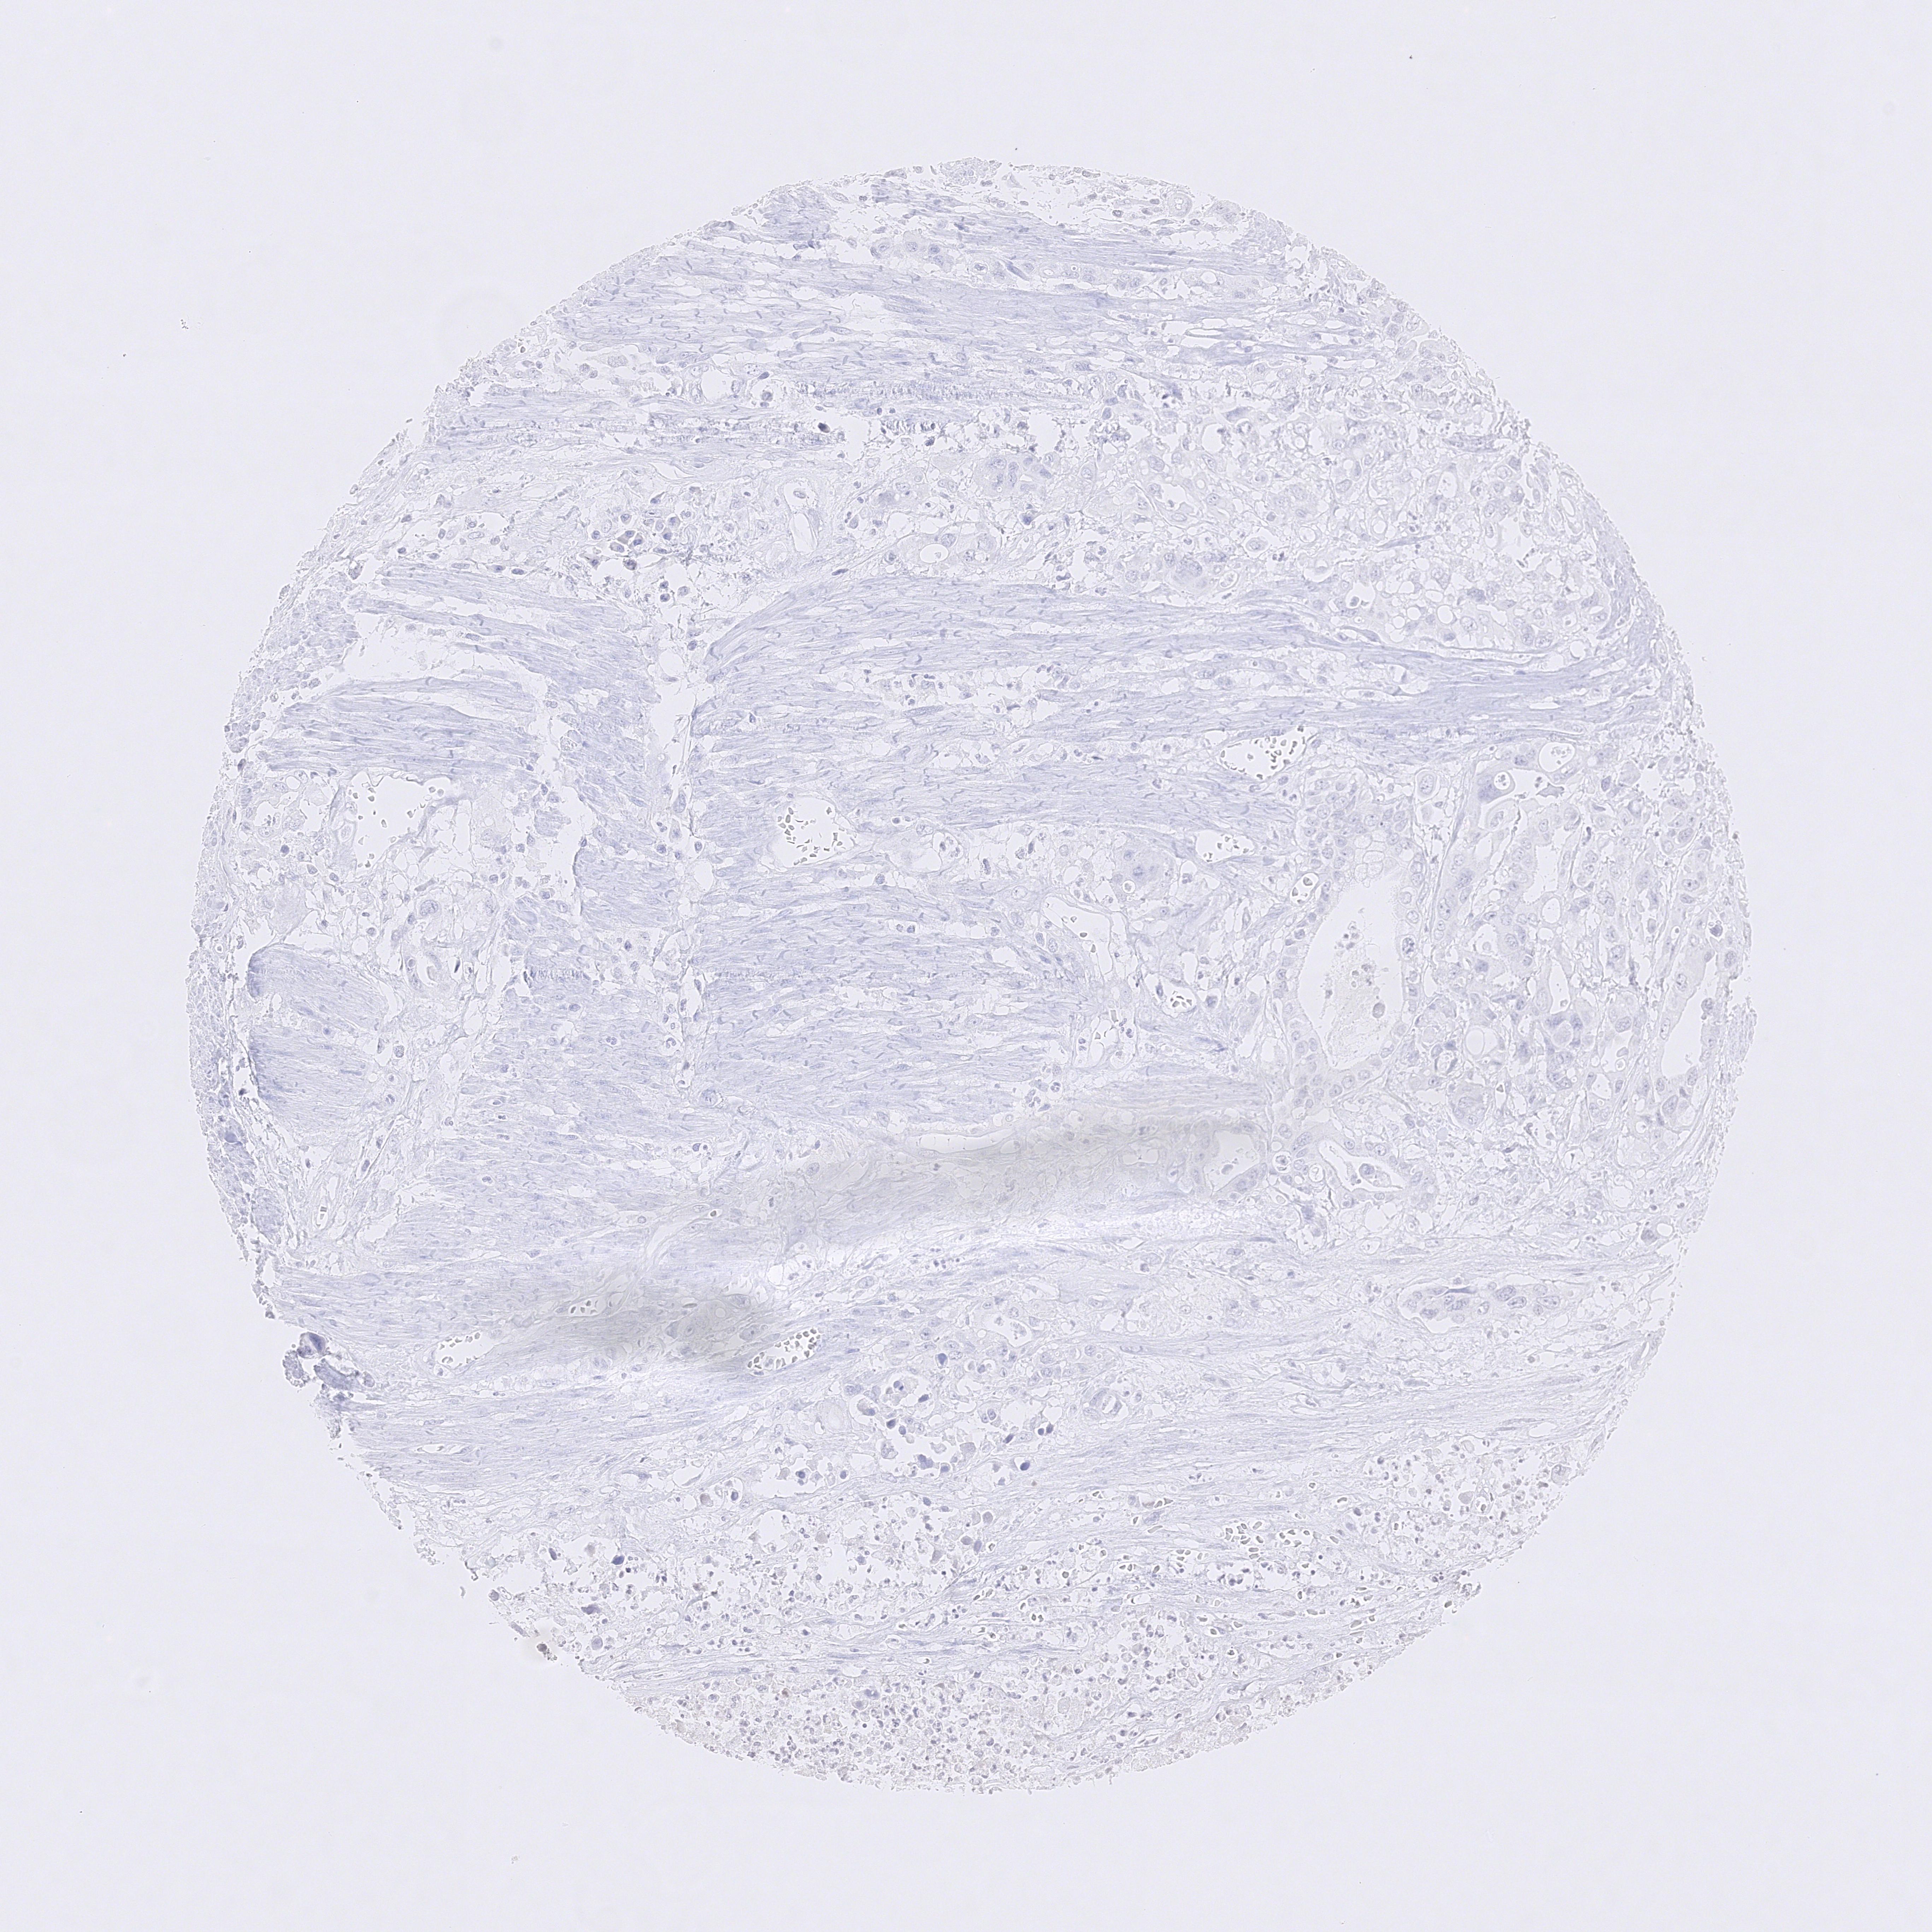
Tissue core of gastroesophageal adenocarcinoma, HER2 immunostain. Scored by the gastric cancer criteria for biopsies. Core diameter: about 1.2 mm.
HER2 IHC score: 0 (negative).